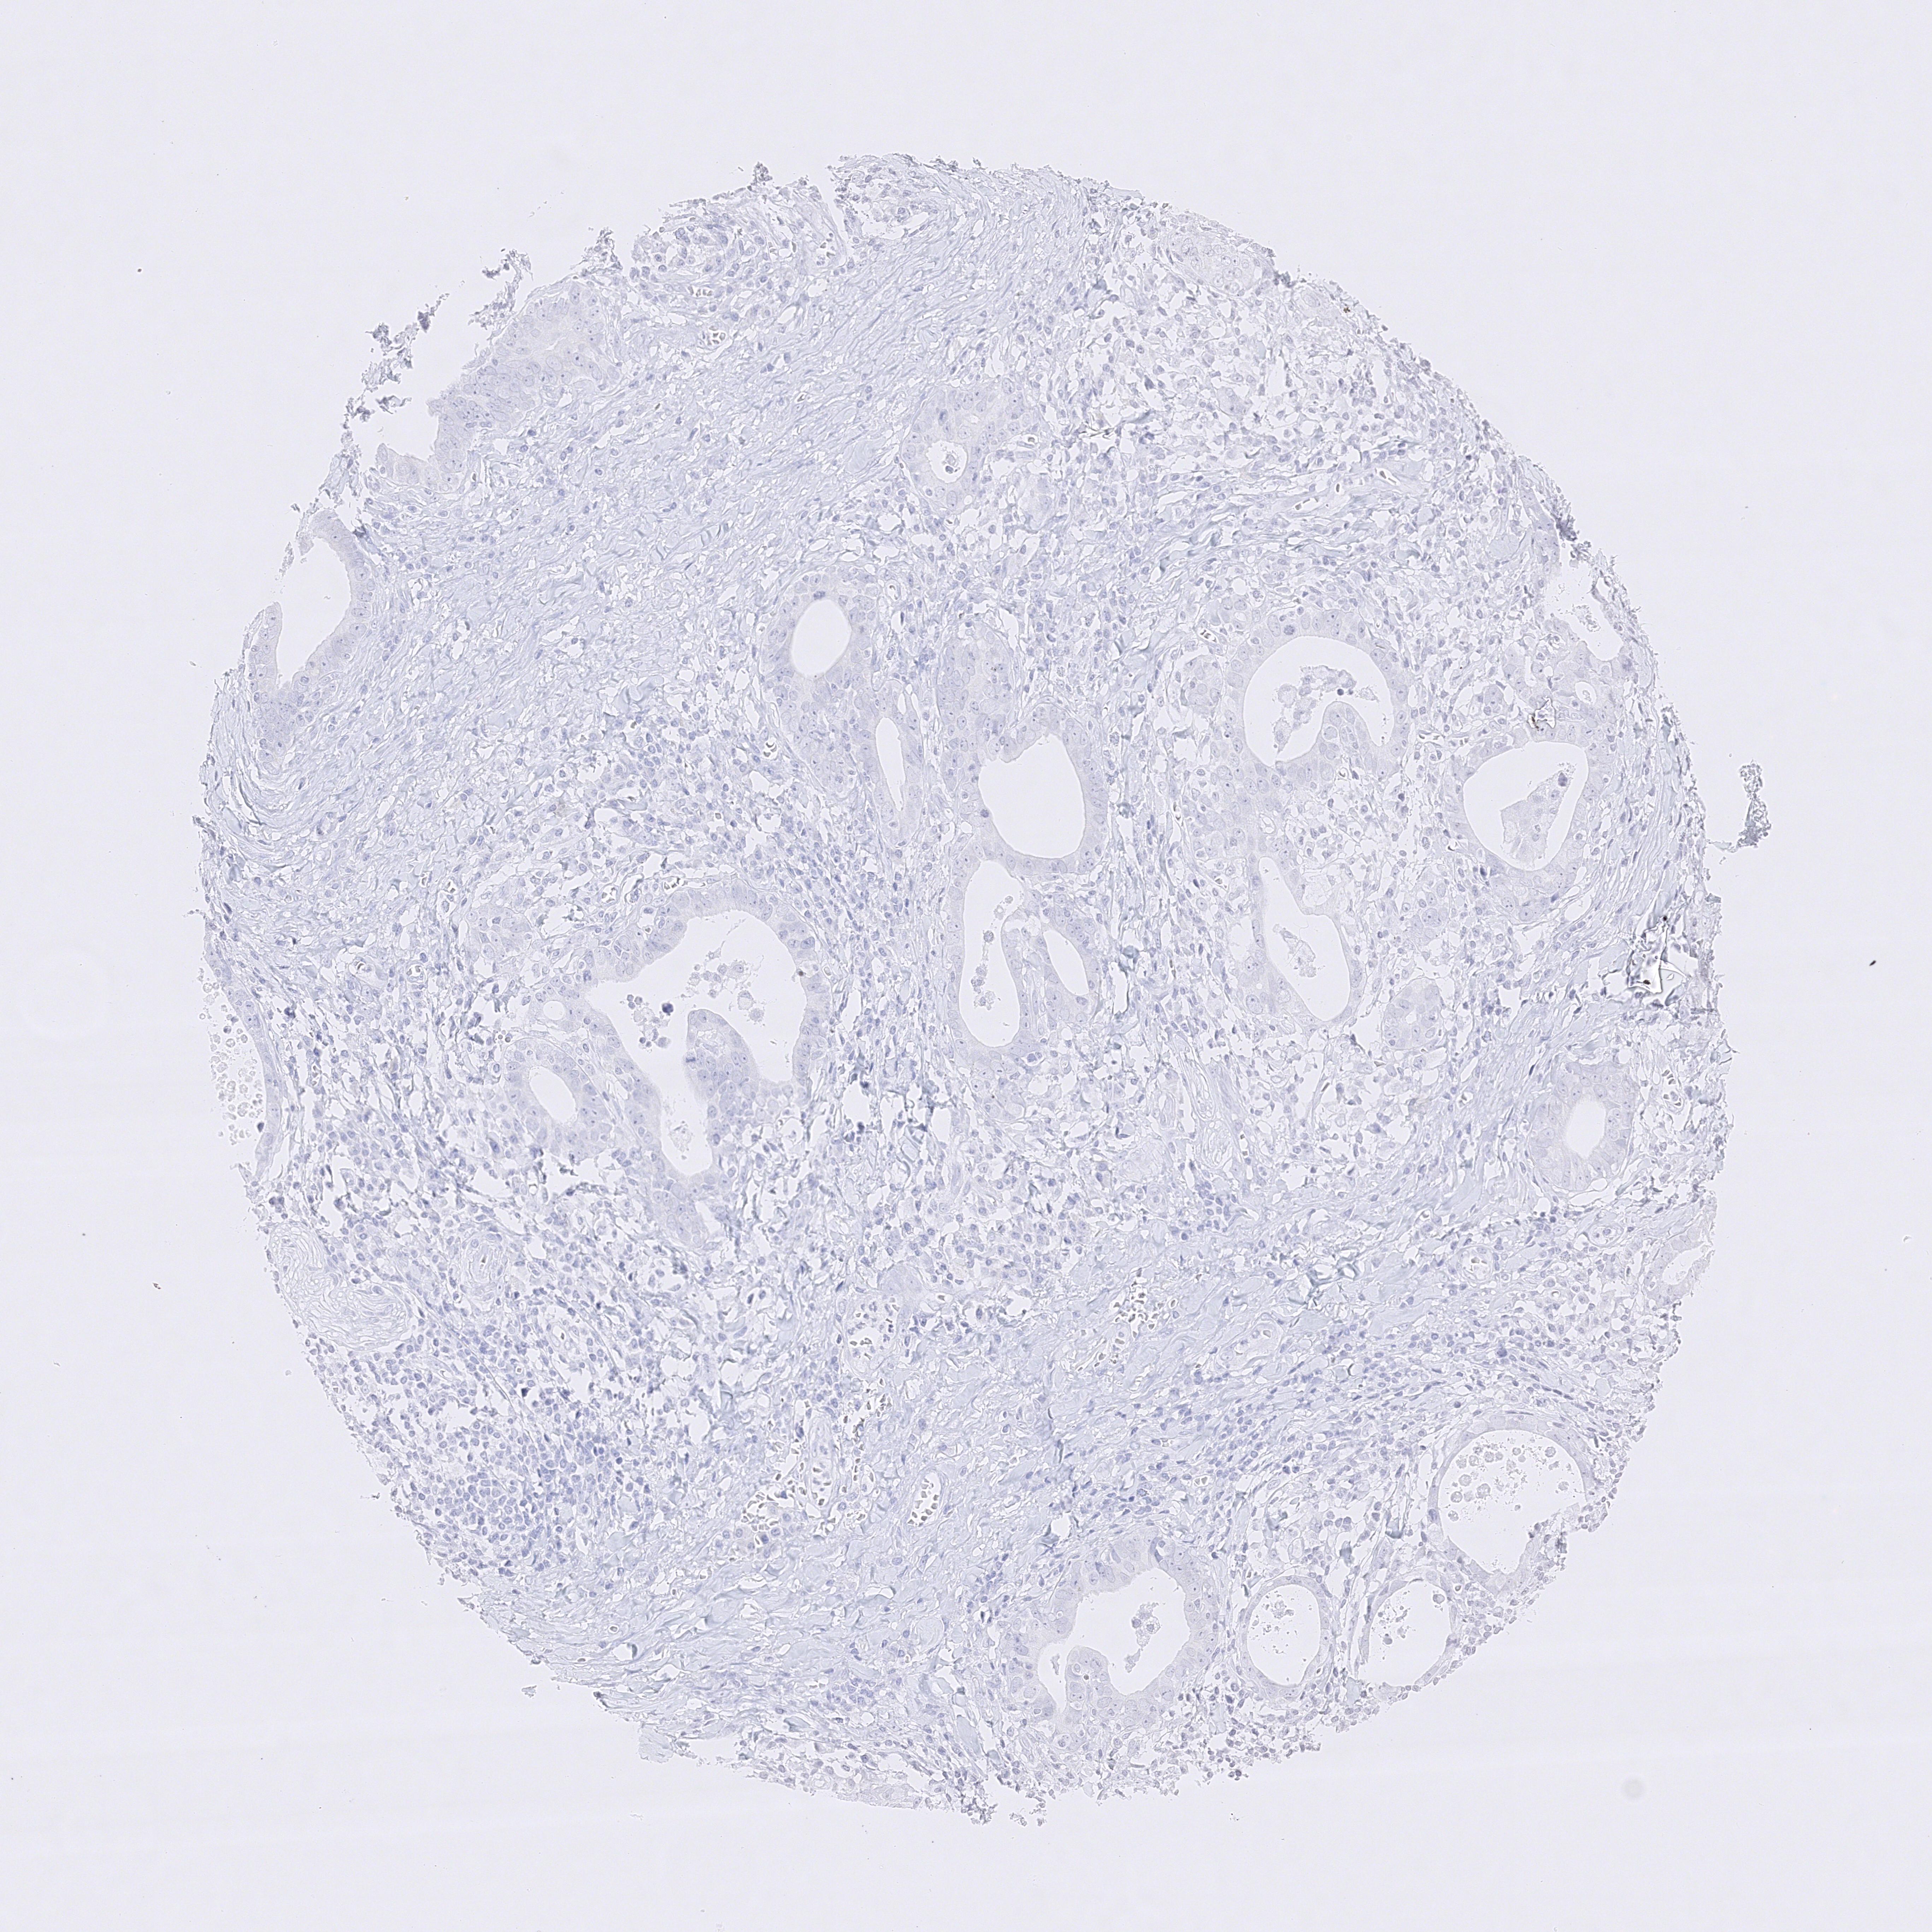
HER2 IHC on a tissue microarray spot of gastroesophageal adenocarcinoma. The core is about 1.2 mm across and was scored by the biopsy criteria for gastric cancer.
IHC score: 0
Interpretation: negative